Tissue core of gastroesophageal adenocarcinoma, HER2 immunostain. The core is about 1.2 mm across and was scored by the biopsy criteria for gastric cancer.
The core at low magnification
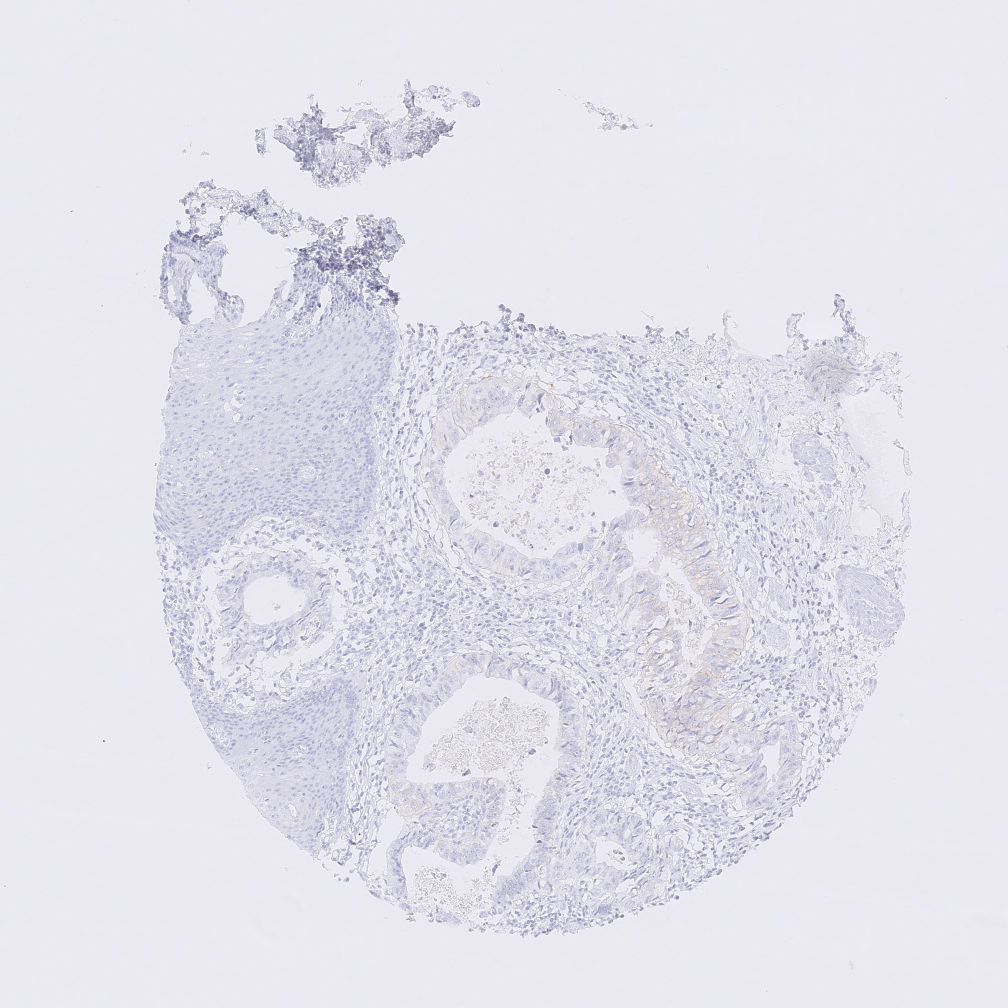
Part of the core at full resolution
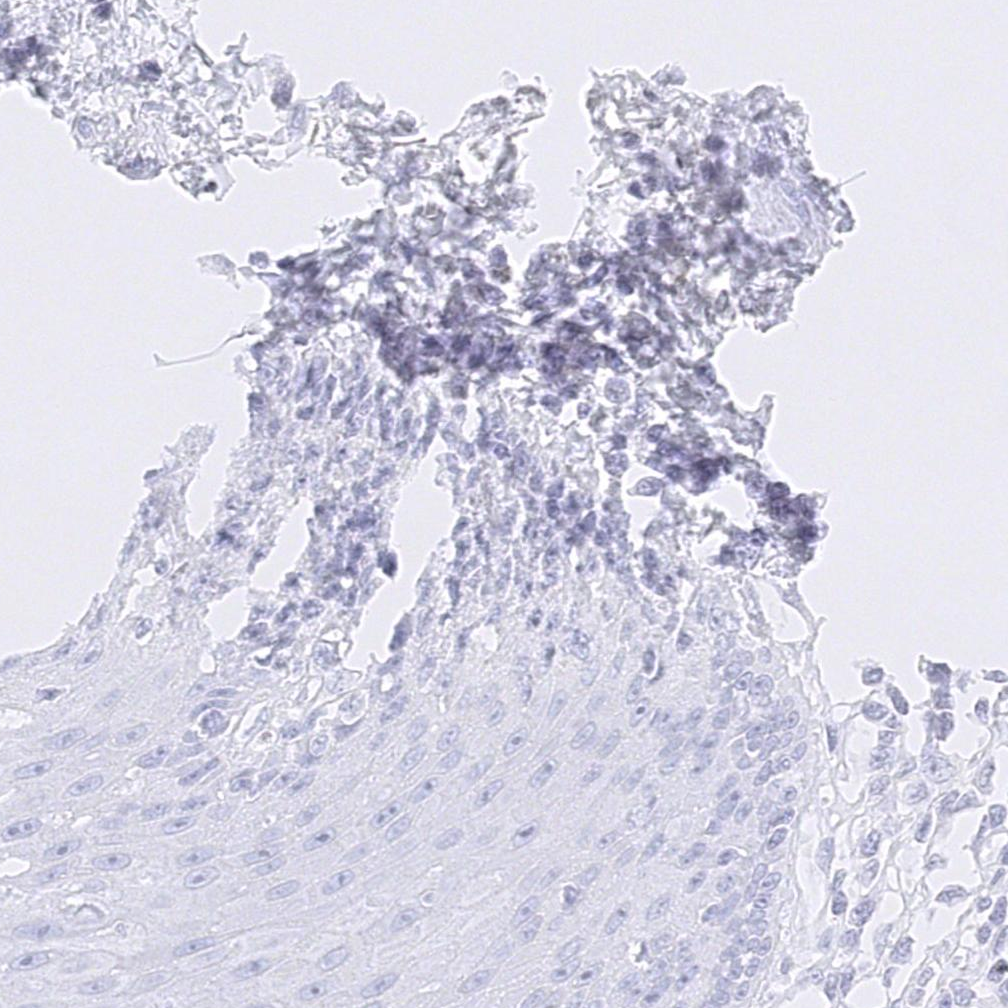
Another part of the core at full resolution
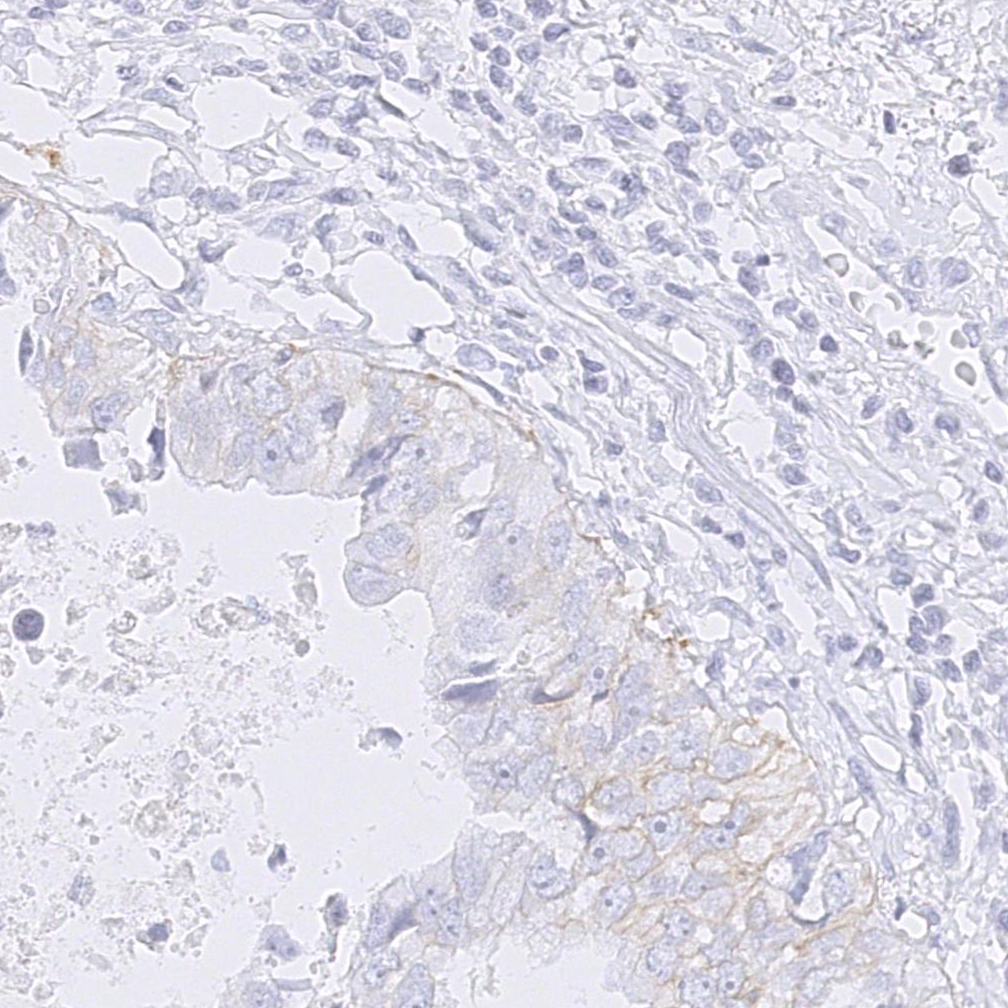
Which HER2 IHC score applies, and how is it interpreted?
Score 0, which is negative.